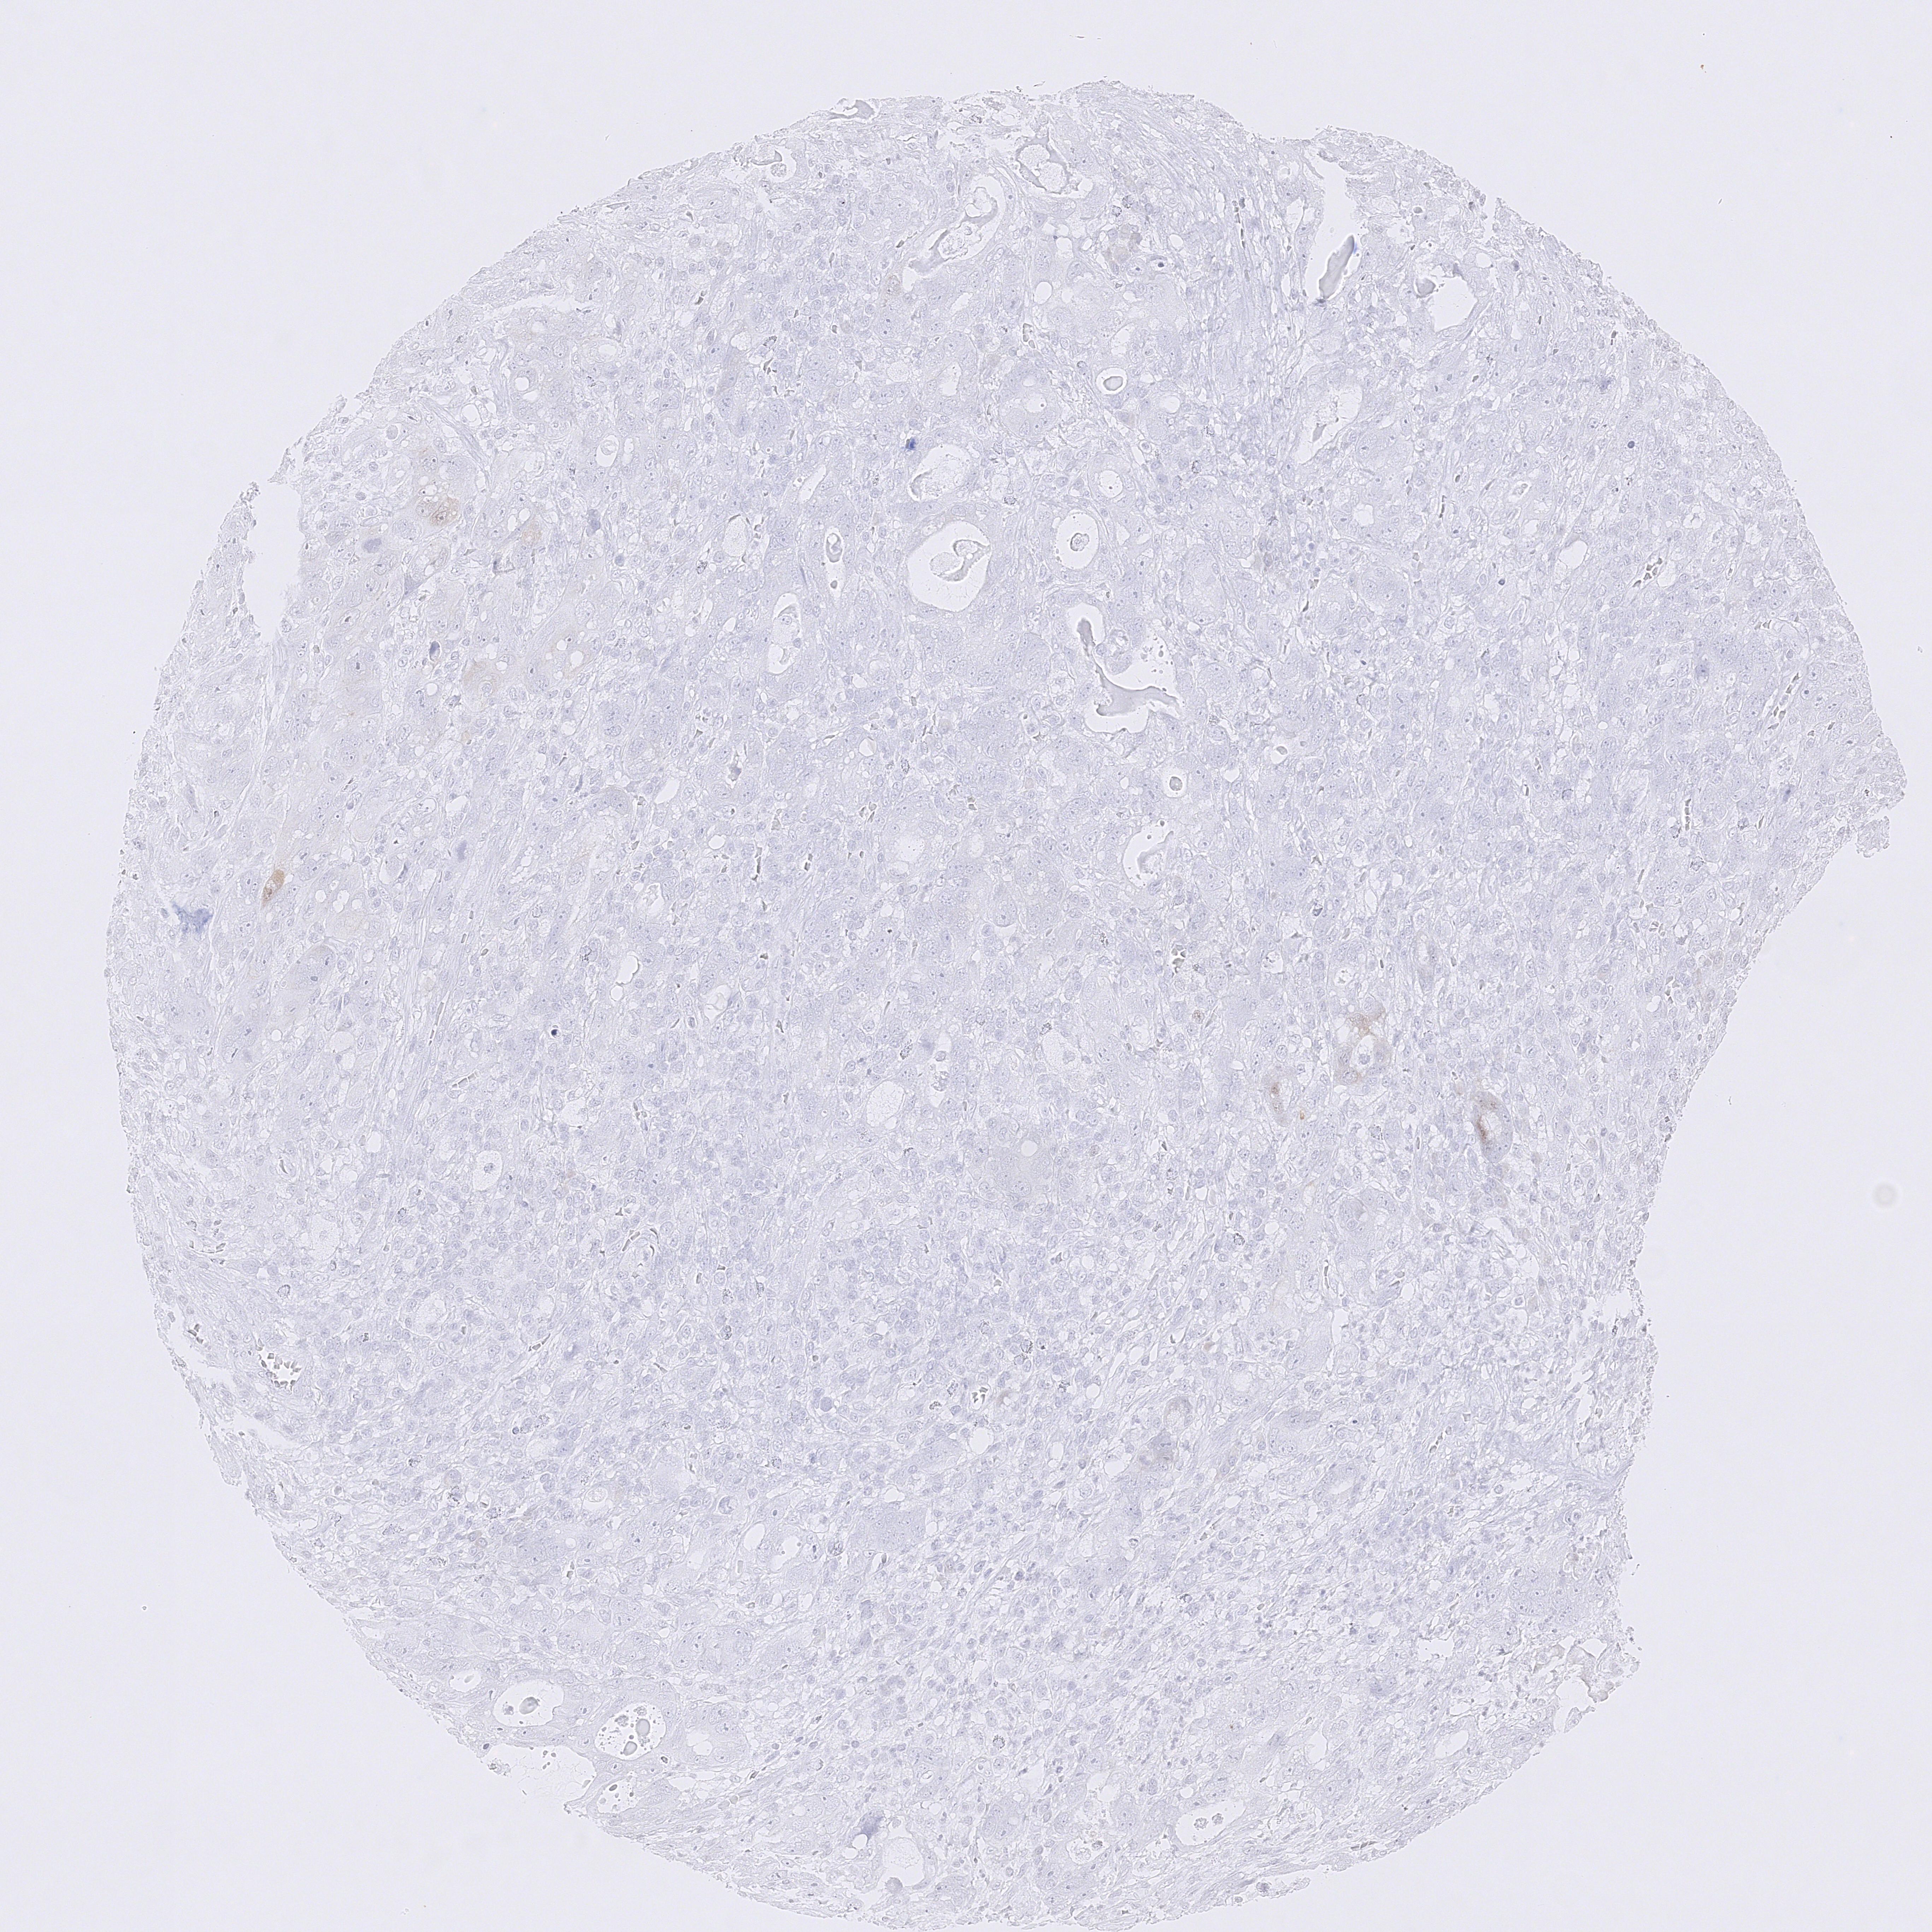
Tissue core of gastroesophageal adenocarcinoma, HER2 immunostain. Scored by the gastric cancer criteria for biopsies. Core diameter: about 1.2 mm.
IHC score: 0
Interpretation: negative